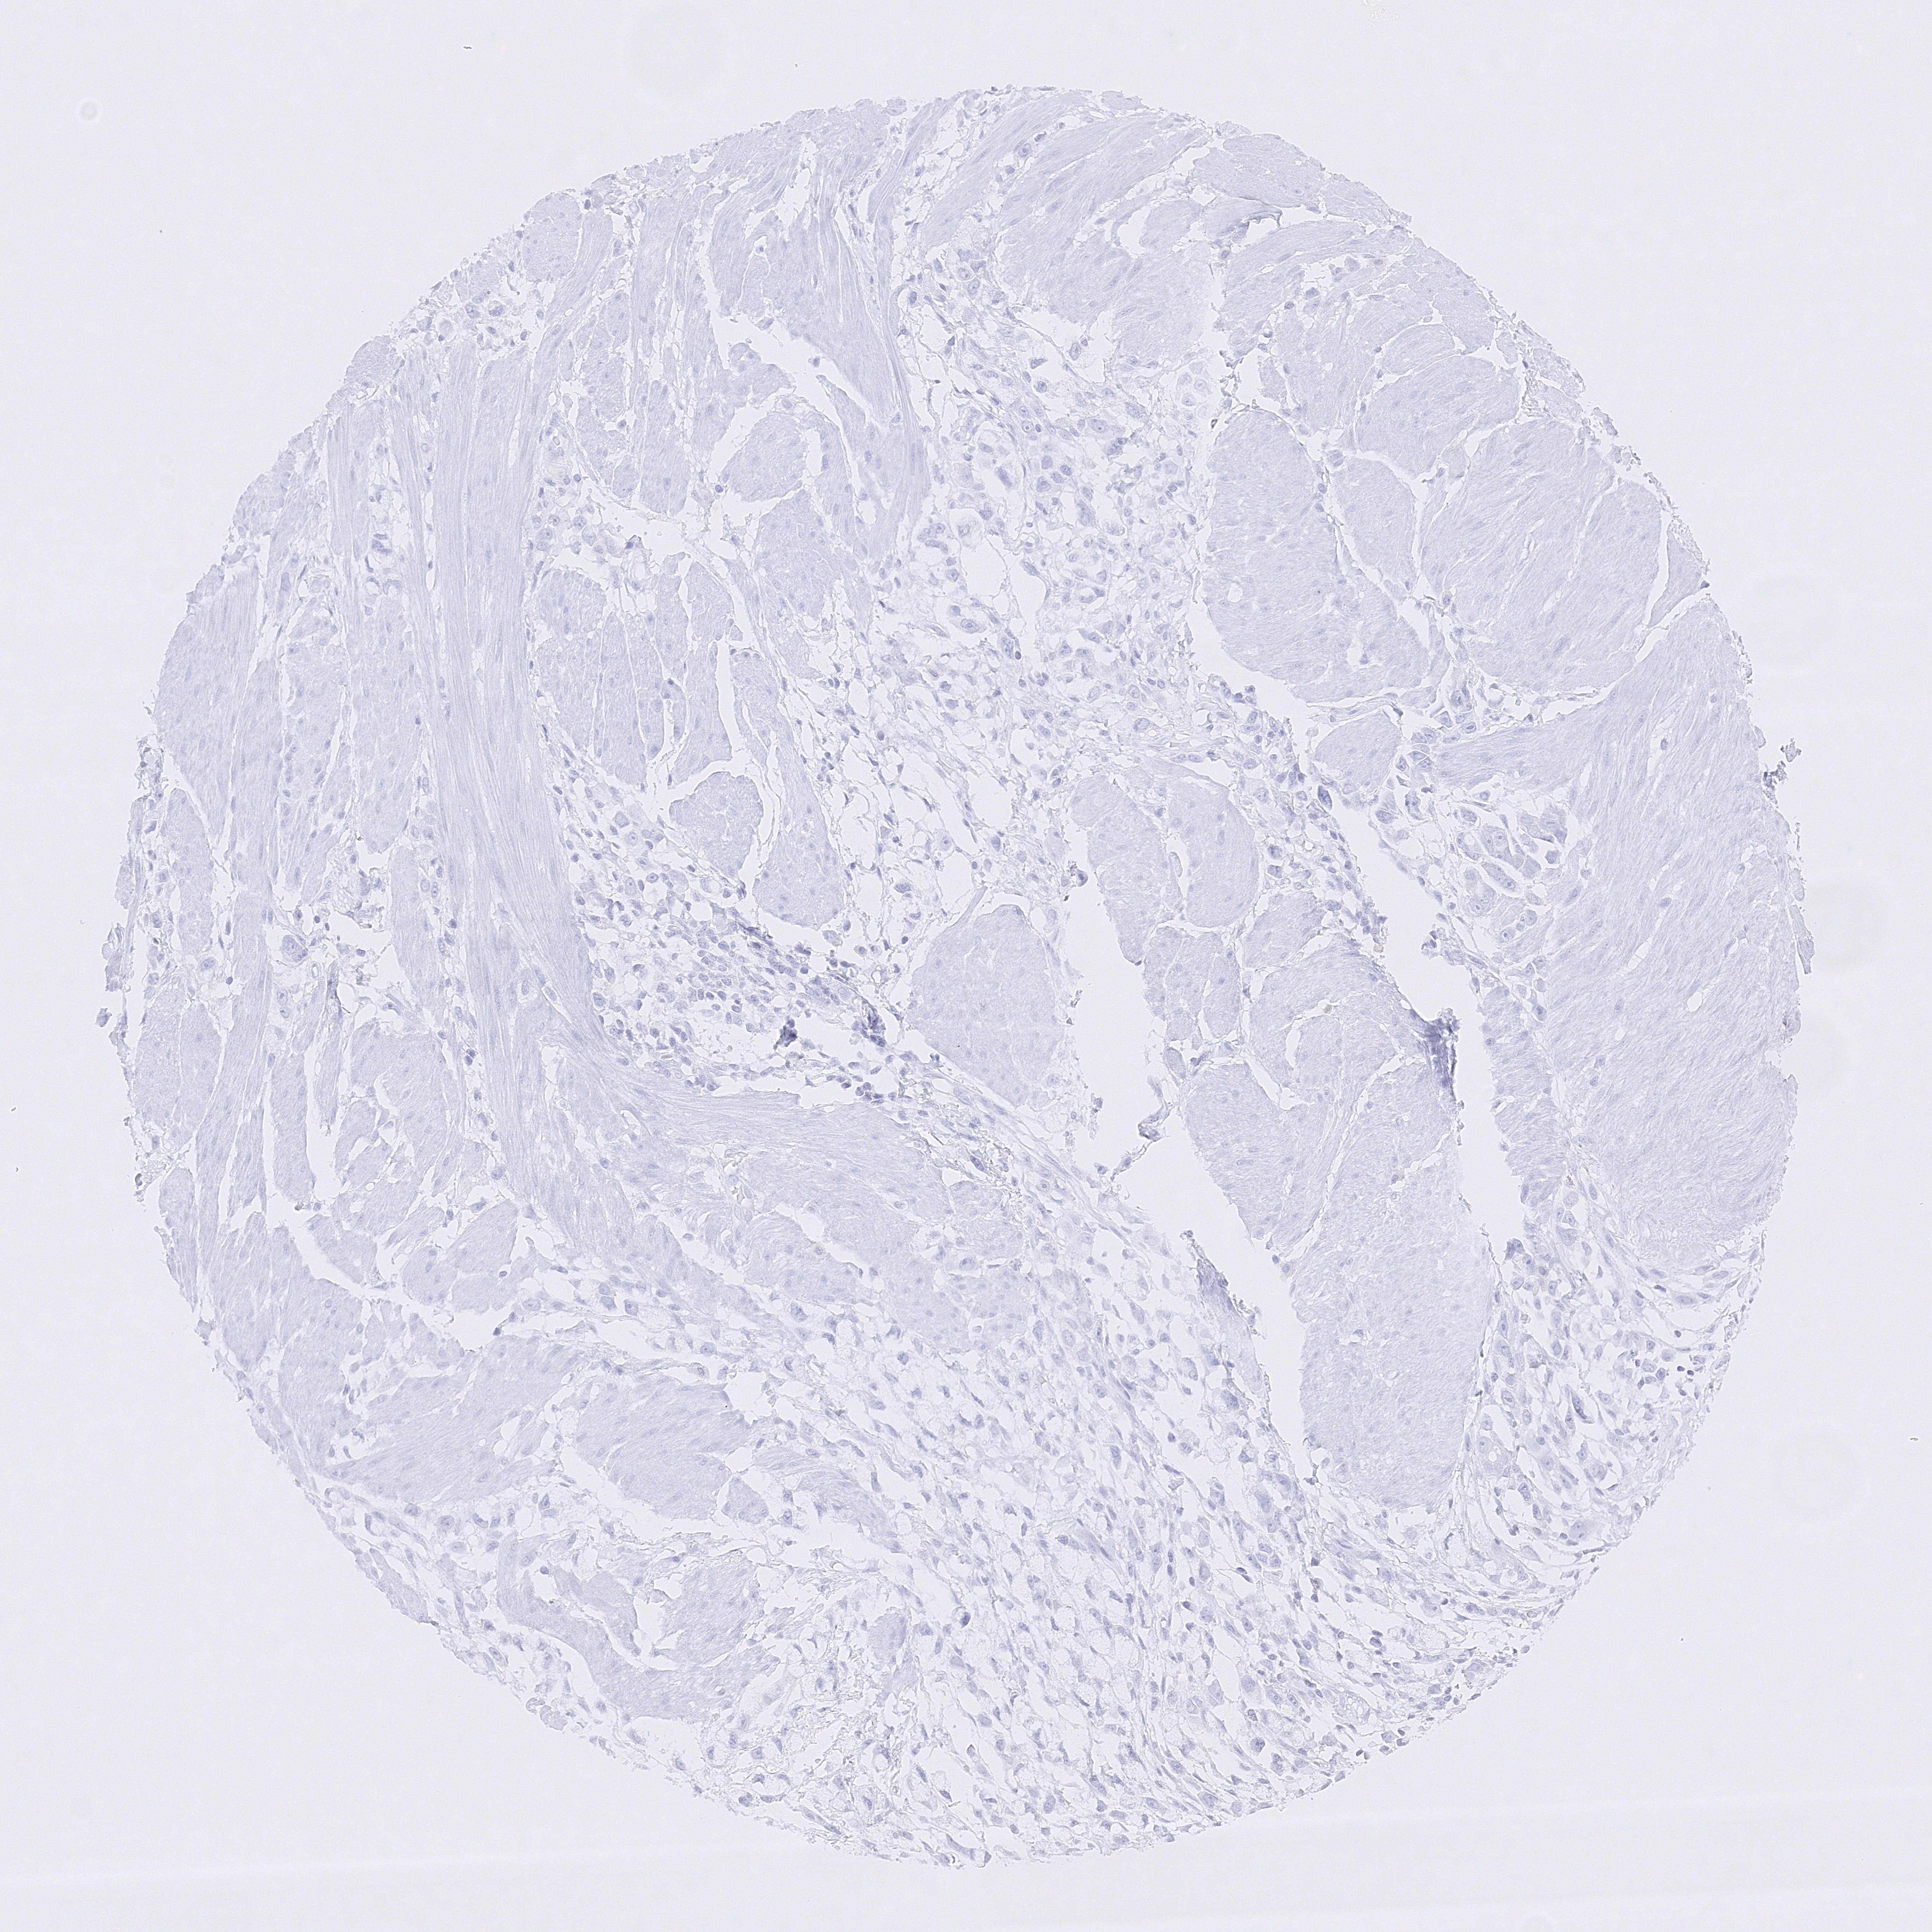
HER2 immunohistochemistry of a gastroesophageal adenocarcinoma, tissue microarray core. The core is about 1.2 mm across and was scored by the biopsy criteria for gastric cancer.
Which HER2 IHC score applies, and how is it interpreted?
Score 0, which is negative.